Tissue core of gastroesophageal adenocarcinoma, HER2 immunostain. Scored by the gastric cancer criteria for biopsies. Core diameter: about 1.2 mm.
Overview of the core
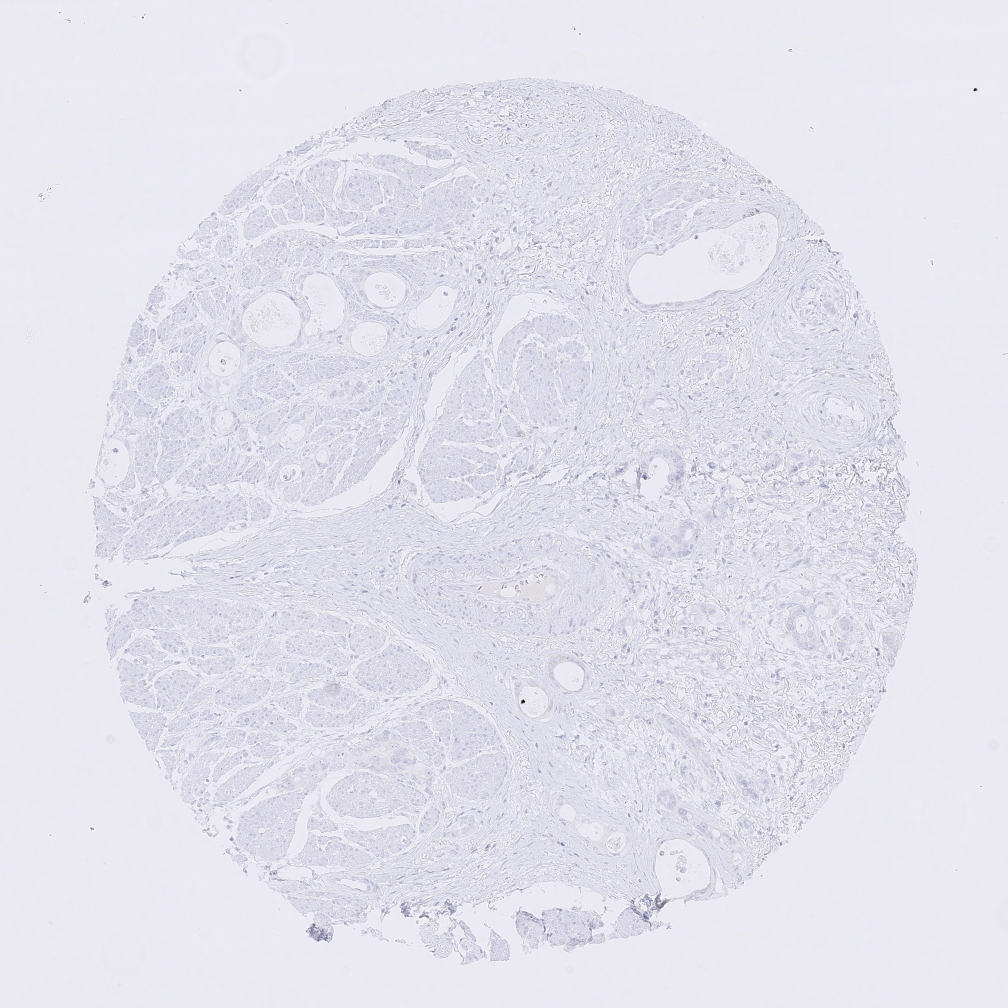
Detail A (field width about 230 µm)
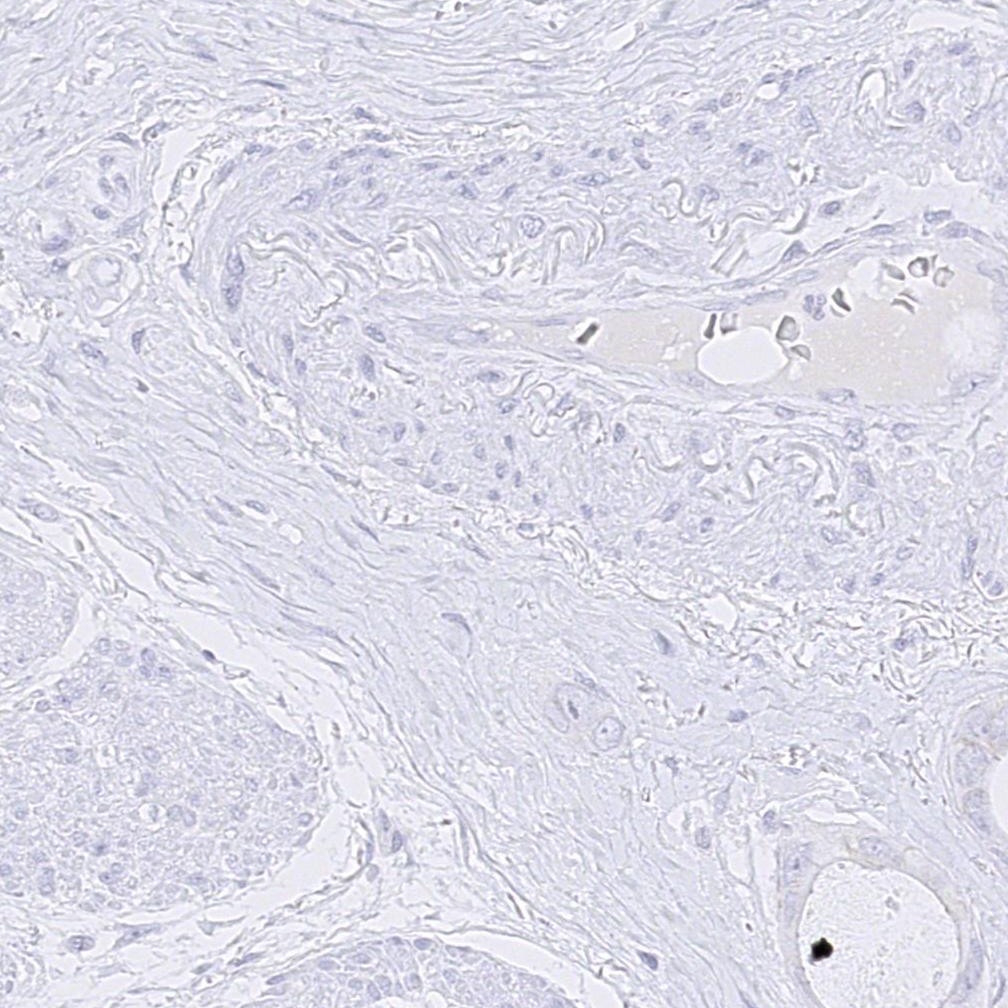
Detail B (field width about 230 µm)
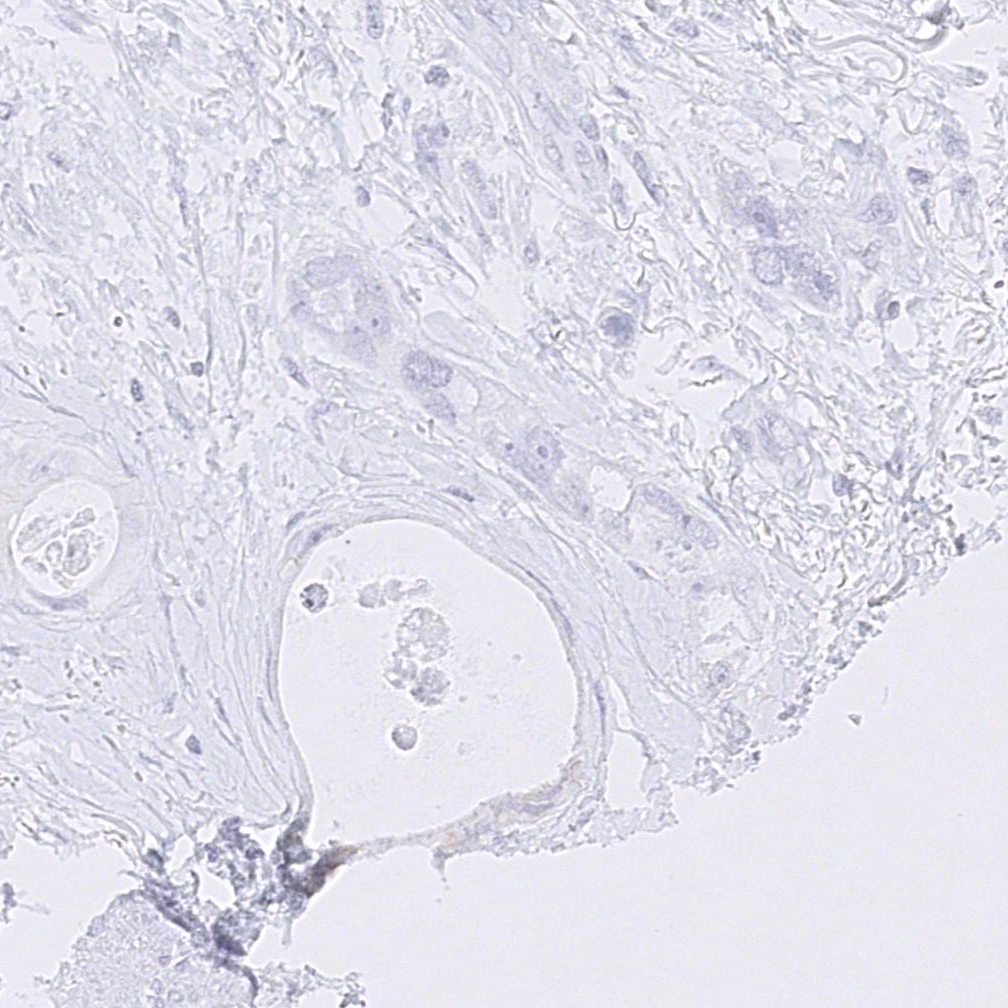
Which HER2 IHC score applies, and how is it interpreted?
Score 0, which is negative.